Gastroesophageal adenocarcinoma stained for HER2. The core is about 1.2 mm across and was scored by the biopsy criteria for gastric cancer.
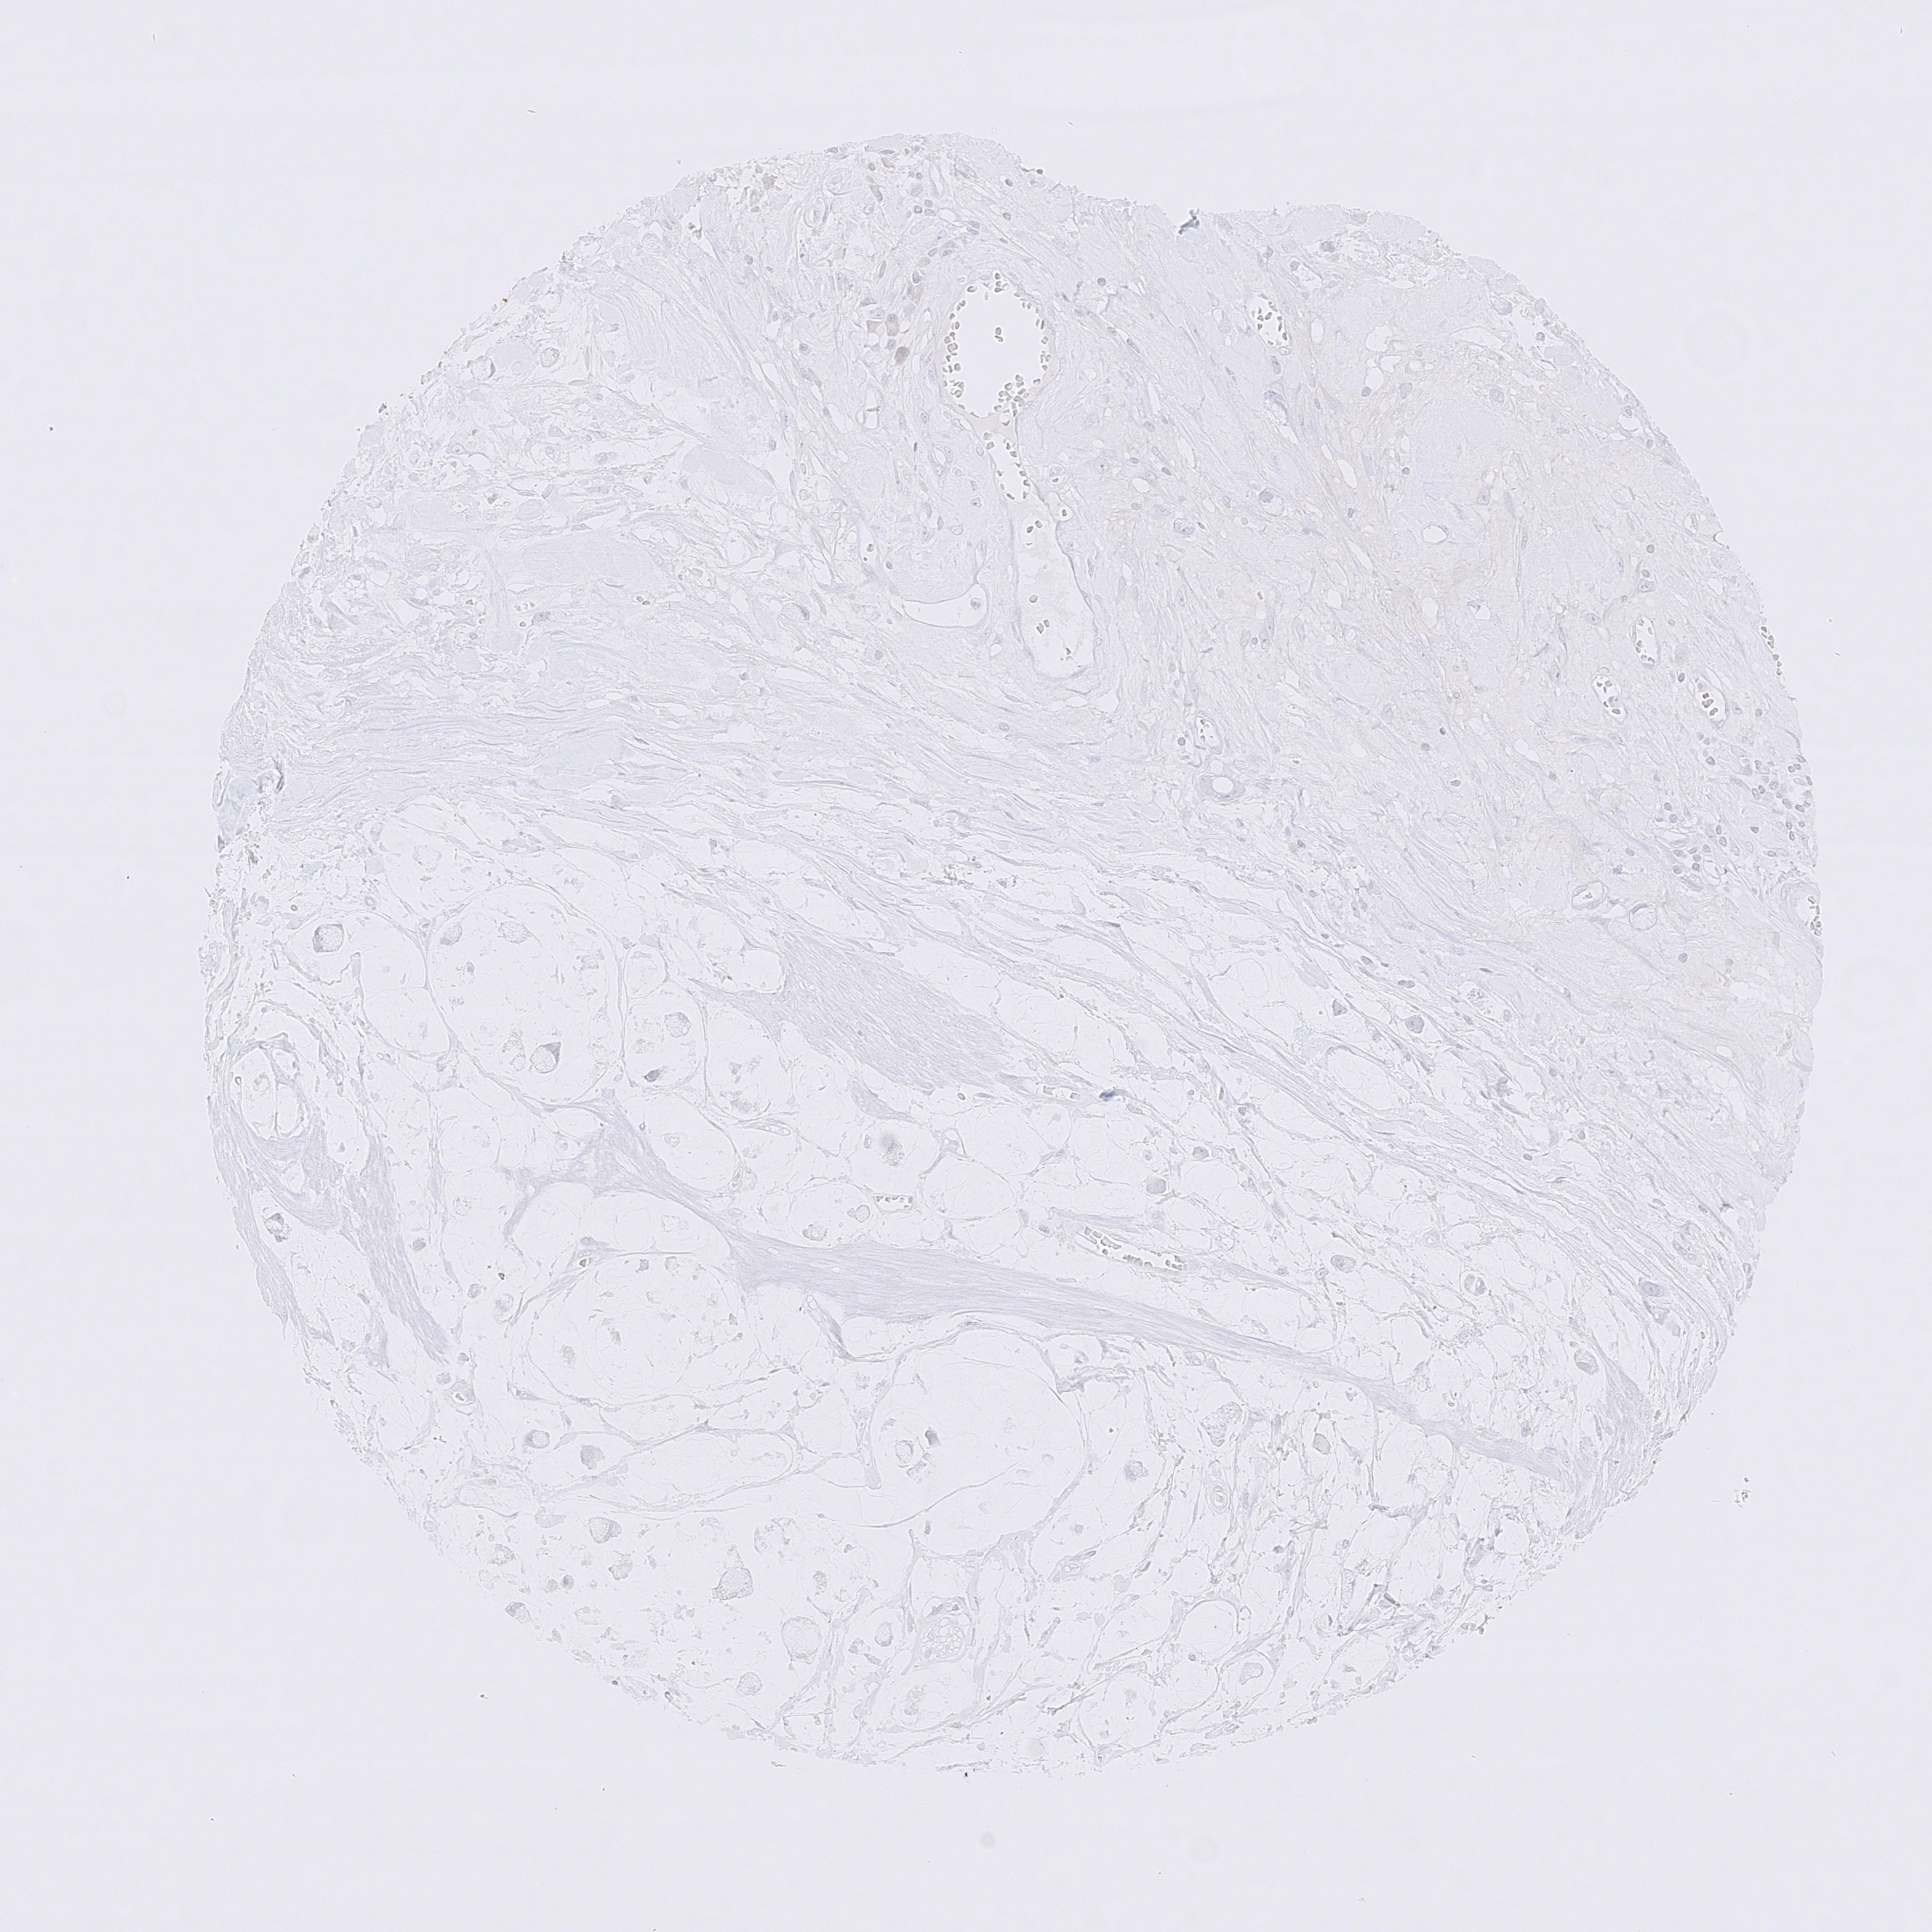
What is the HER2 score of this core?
Score 0, which is negative.